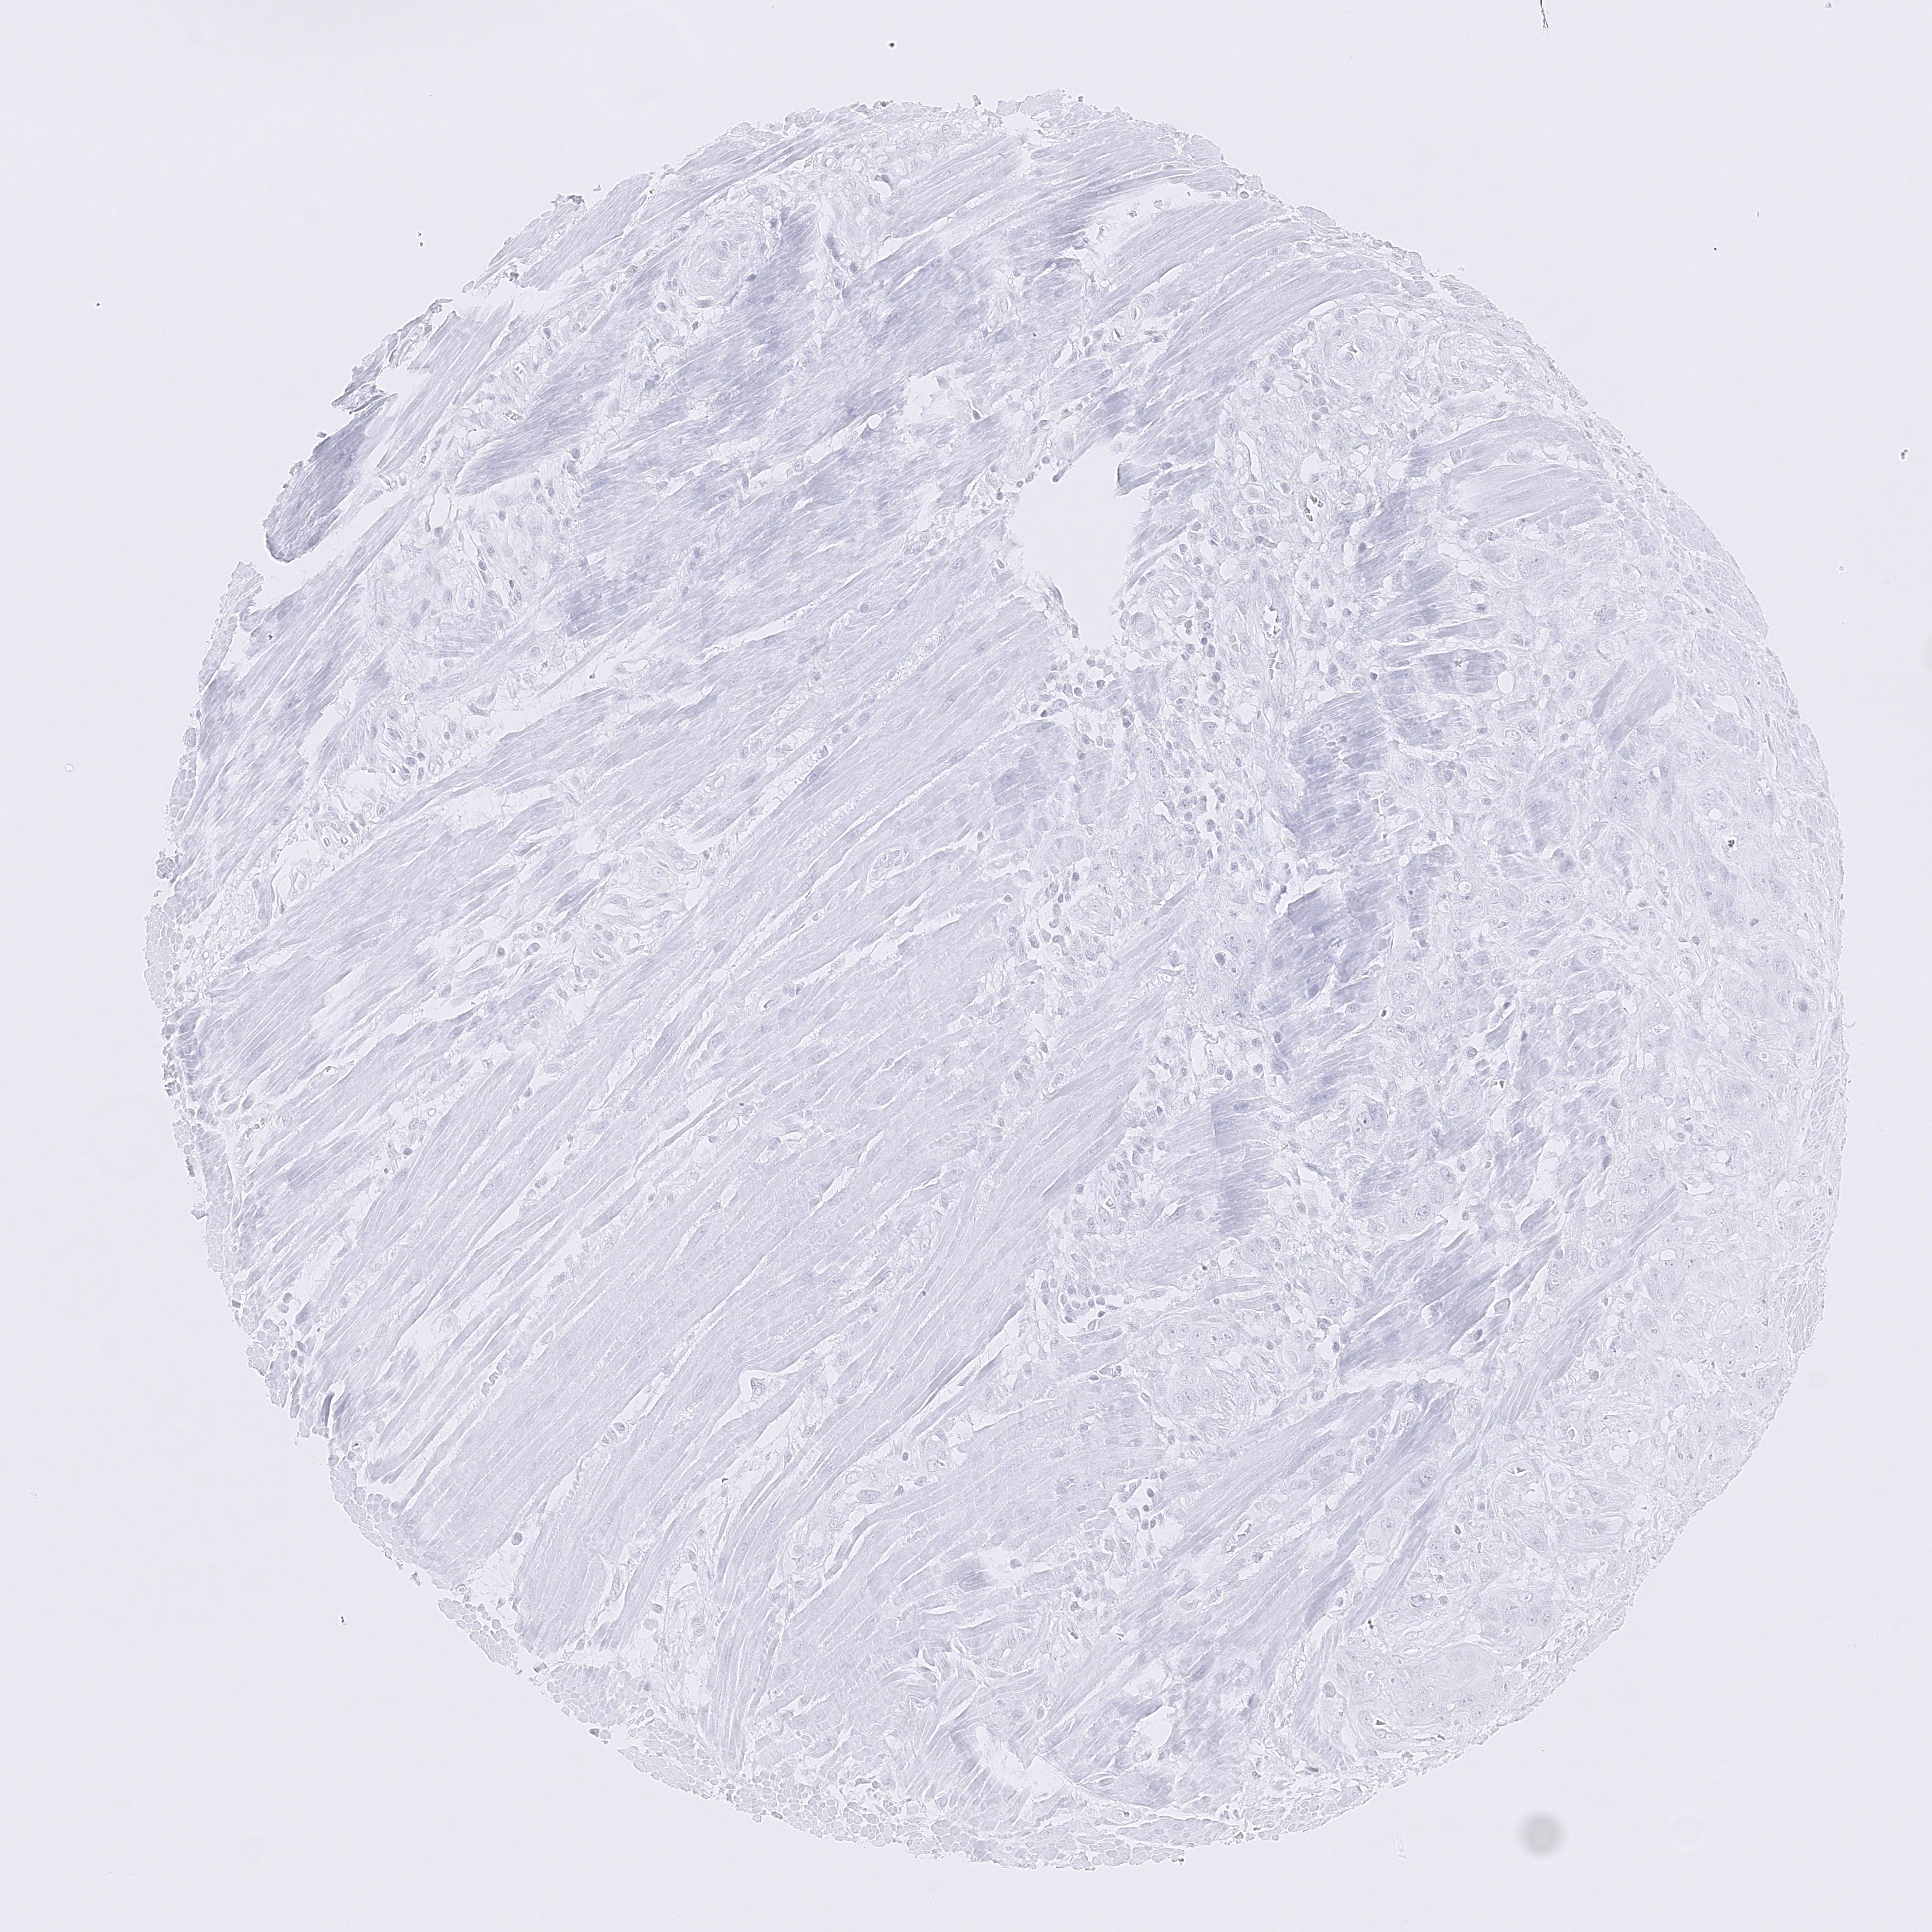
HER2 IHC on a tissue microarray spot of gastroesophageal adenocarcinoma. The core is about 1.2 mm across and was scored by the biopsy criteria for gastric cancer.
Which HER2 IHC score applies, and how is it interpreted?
IHC score 0, defined as no group of 5 or more tumor cells with membrane staining. The result is negative.